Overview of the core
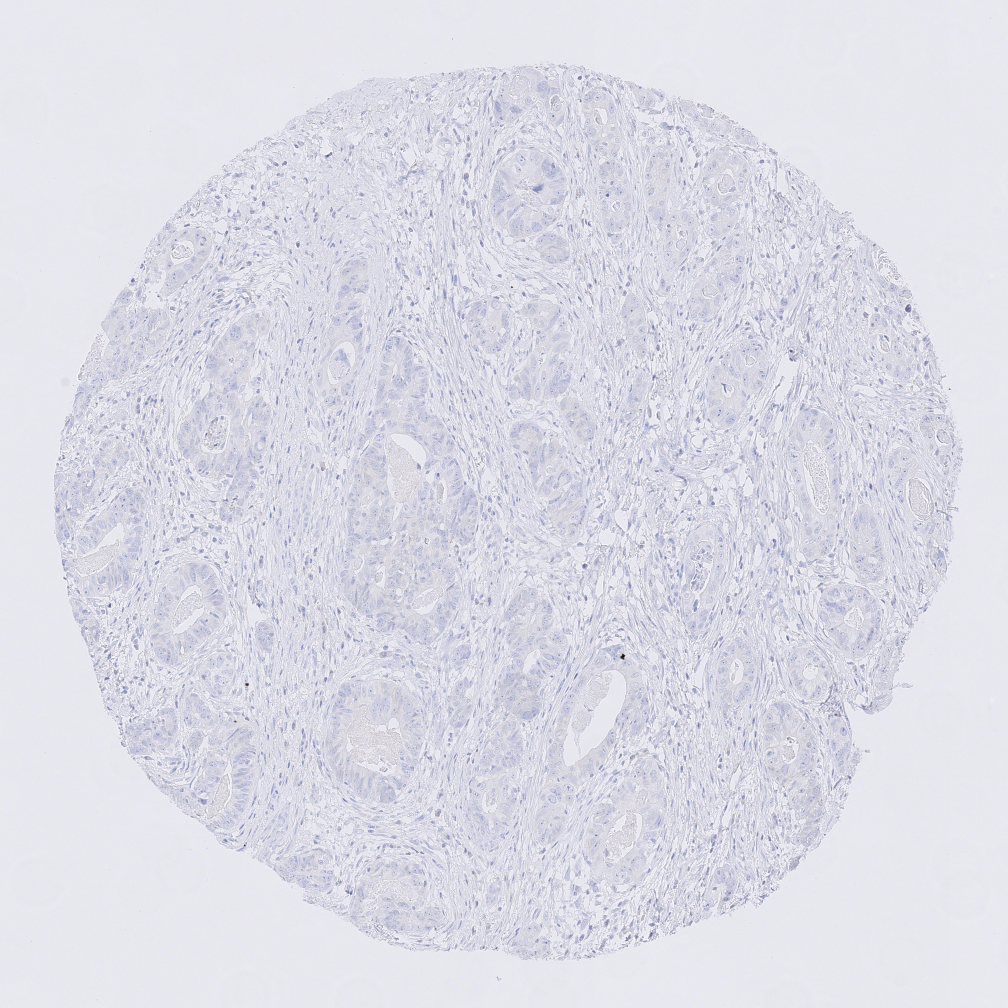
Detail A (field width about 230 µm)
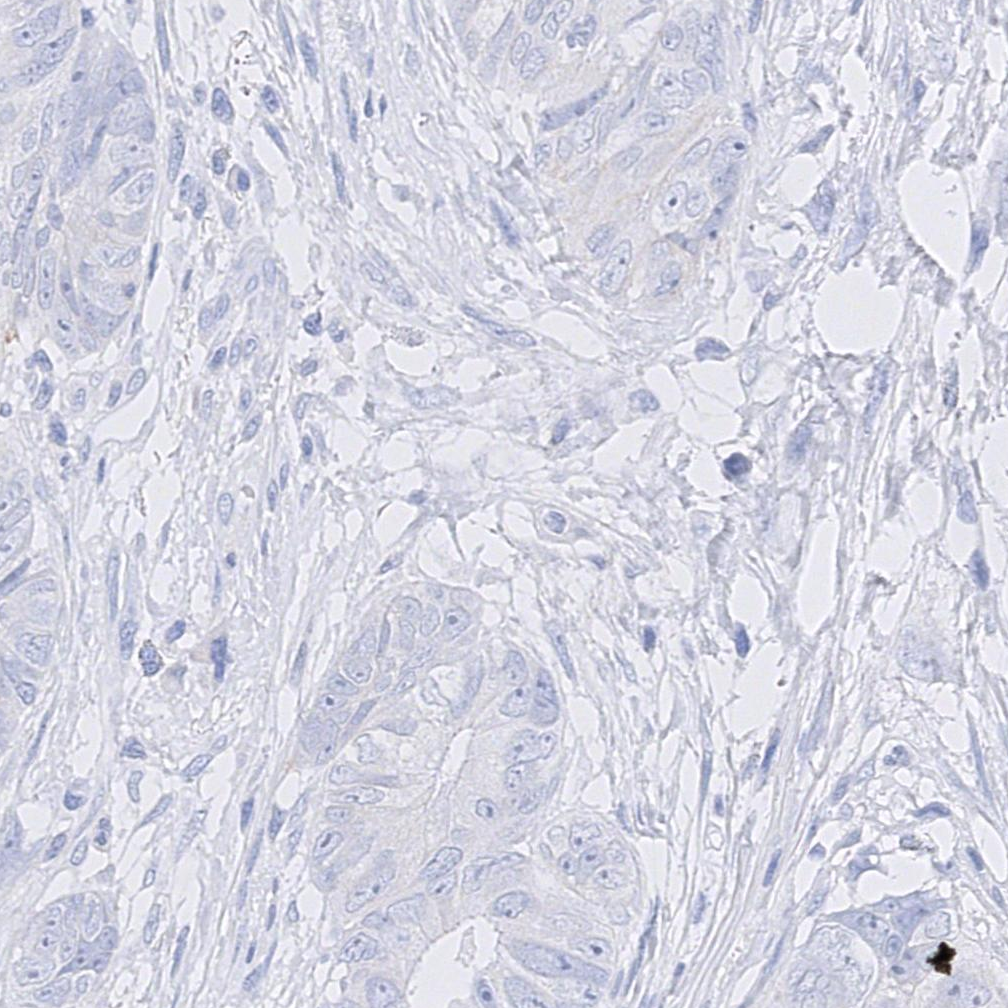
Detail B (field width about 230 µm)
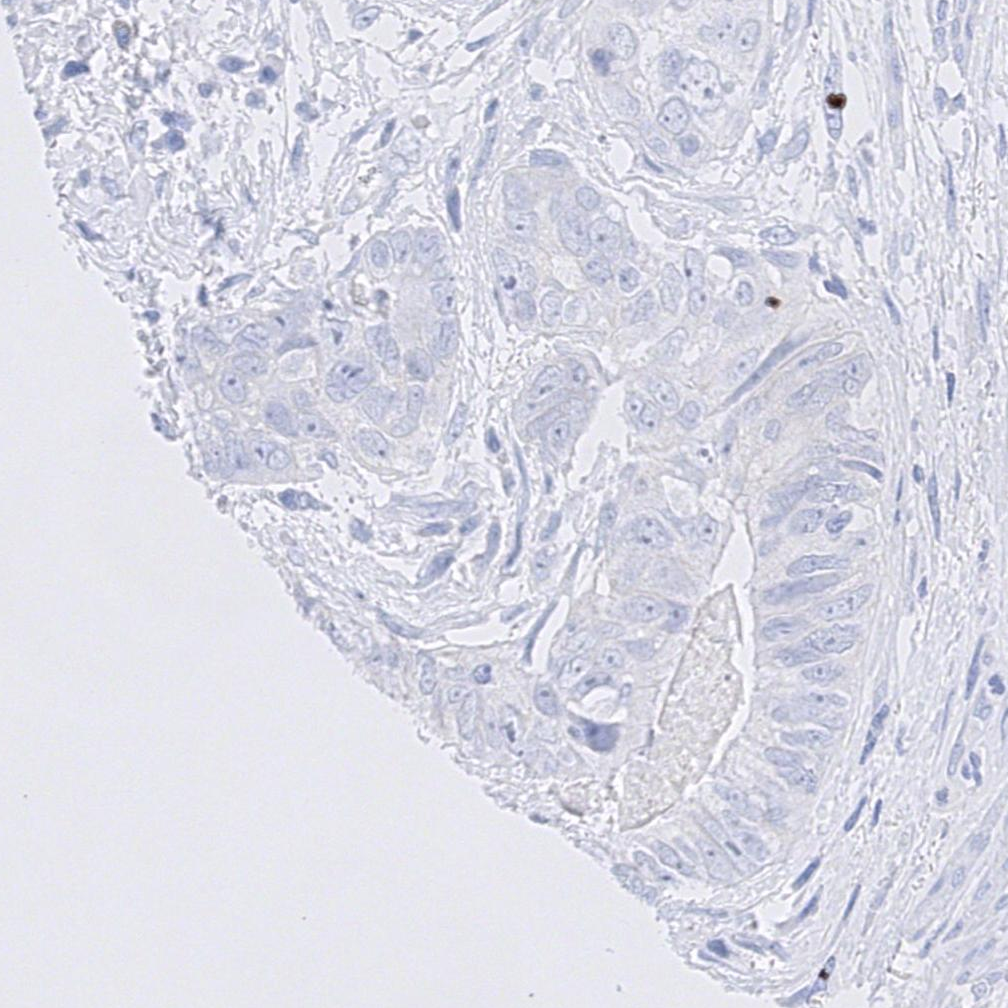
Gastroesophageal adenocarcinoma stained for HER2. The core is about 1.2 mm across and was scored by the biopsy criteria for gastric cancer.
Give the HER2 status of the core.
The core is HER2-negative.